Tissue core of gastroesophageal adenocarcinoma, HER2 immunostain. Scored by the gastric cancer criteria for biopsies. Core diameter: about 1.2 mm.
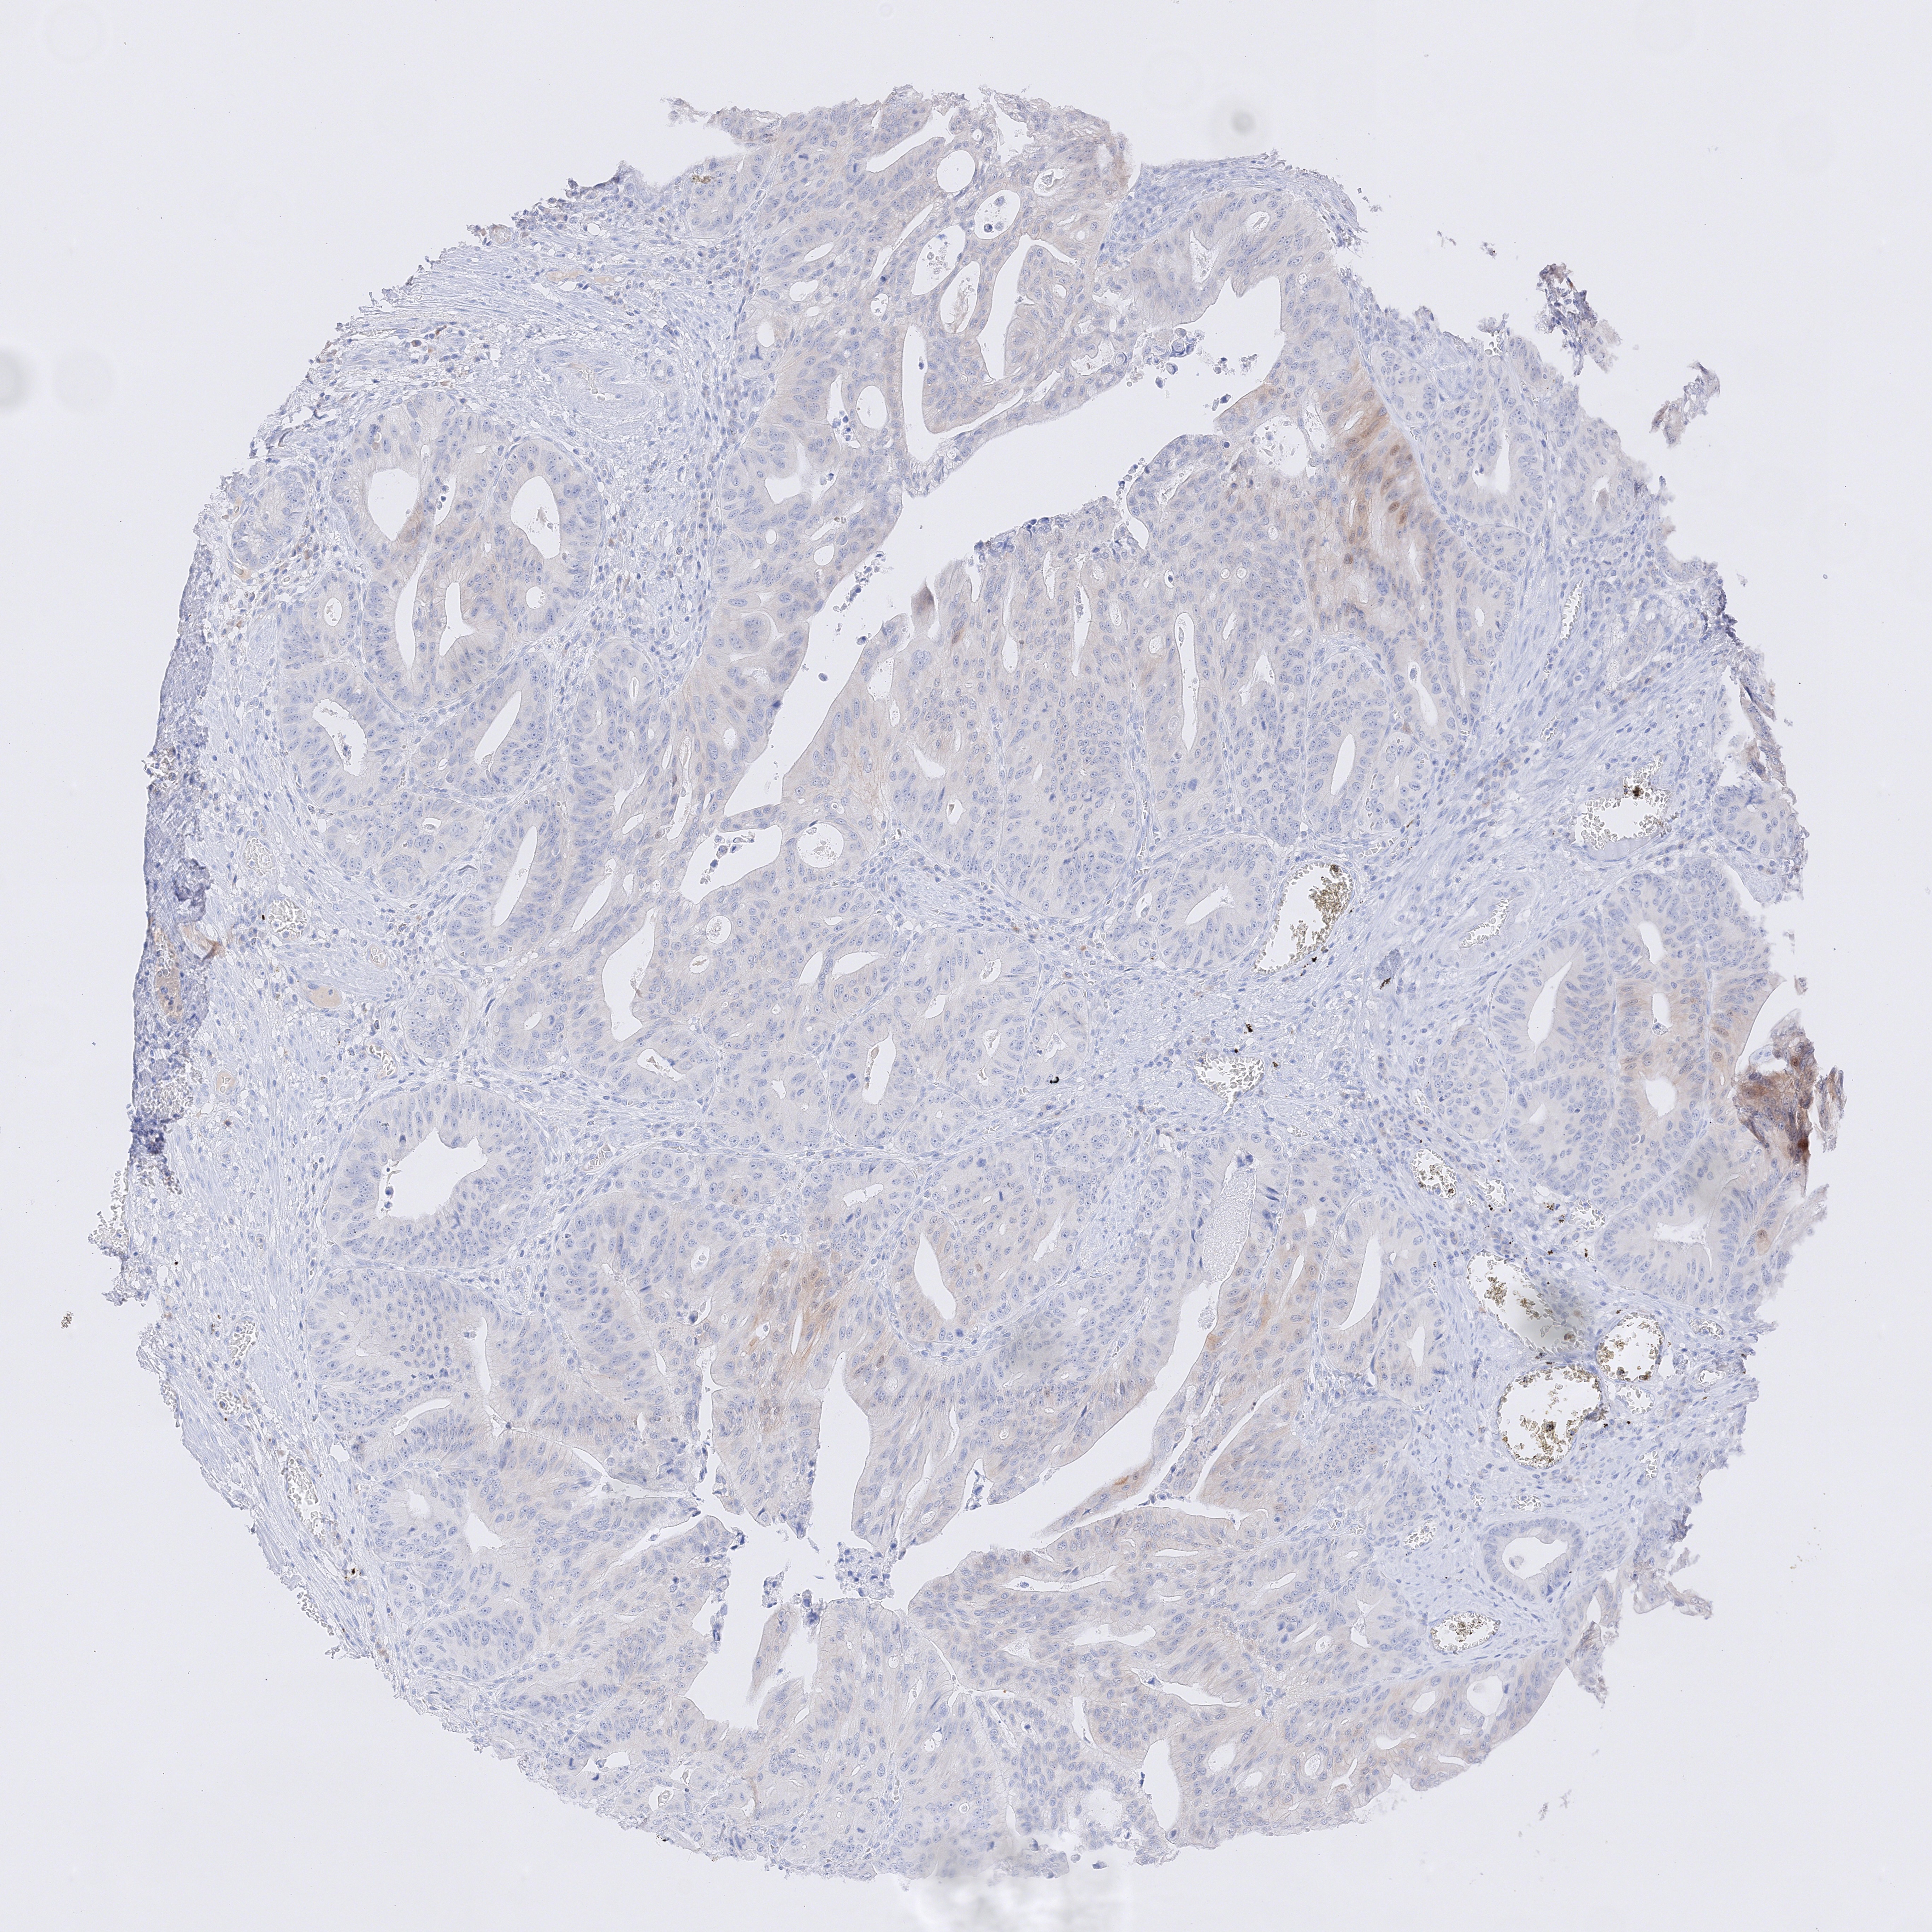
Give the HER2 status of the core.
HER2 status: negative.